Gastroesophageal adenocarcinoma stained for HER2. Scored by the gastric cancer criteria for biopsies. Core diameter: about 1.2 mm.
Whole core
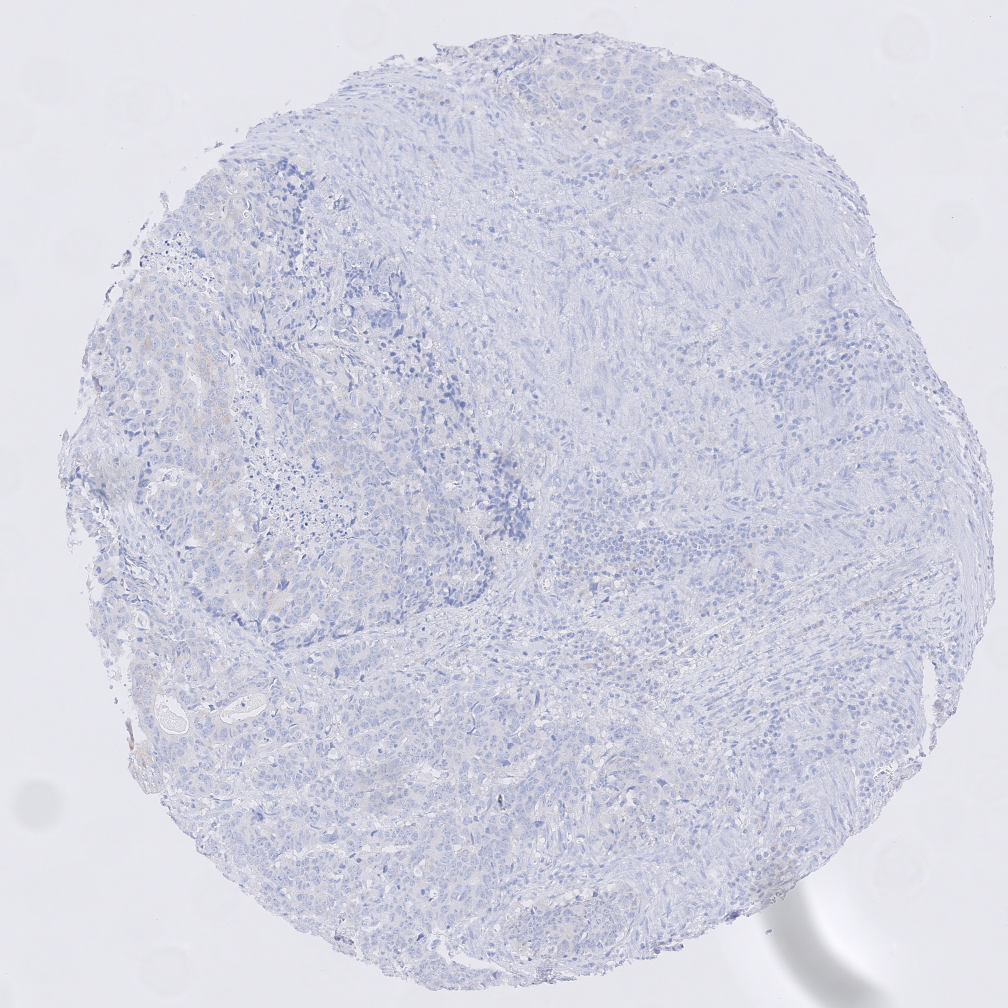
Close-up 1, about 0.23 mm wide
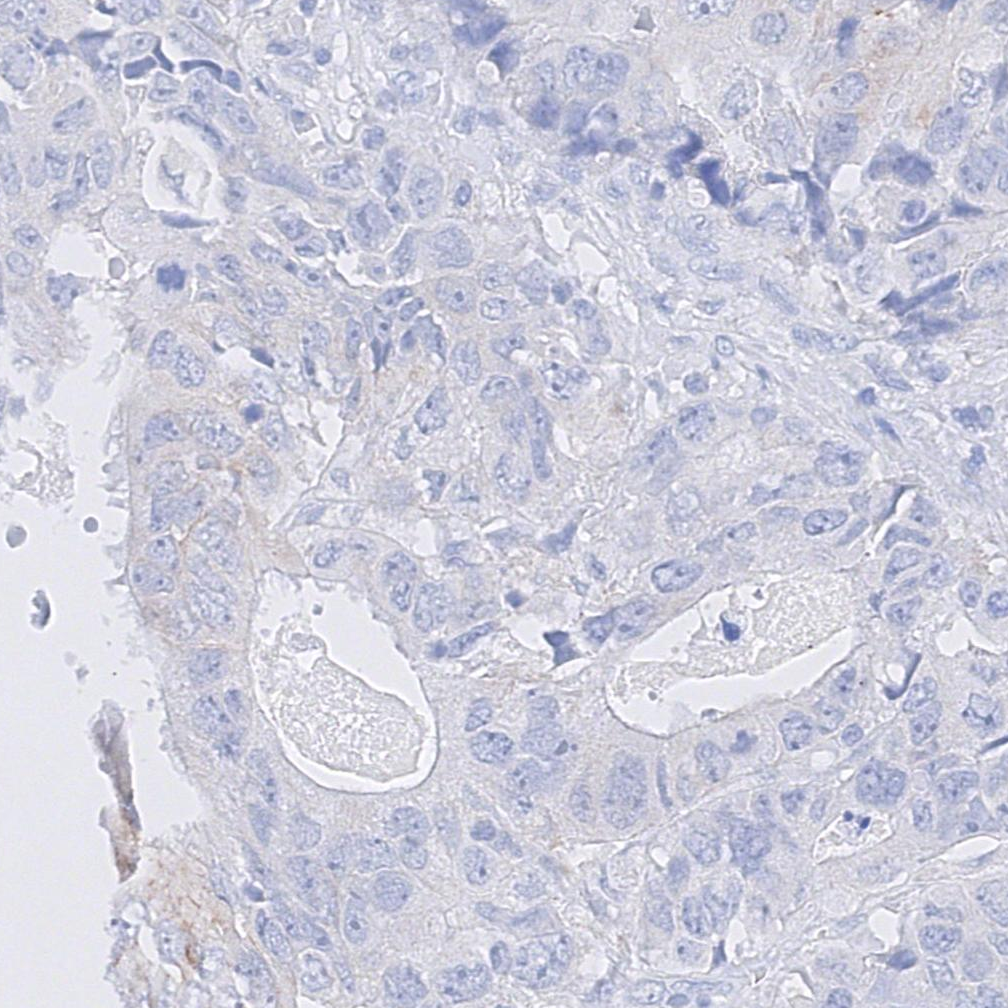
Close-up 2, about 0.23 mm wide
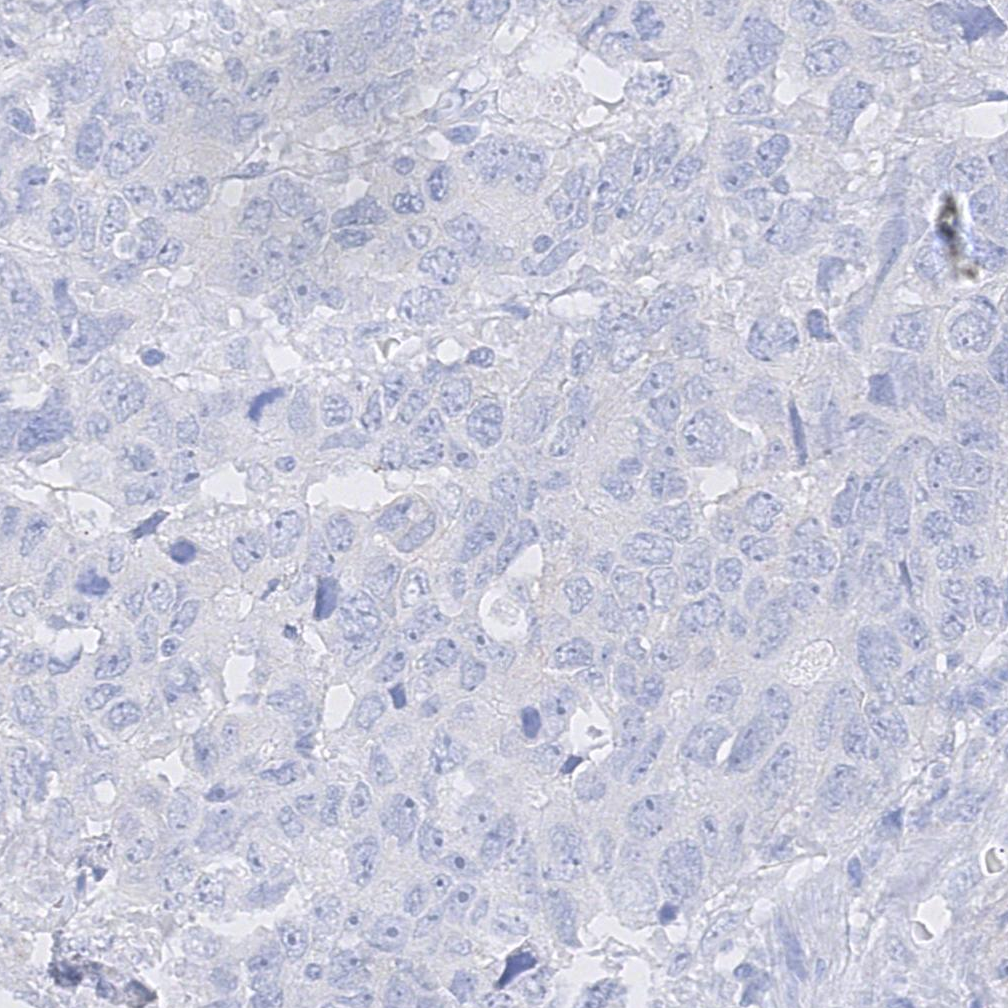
This core's HER2 status is negative.